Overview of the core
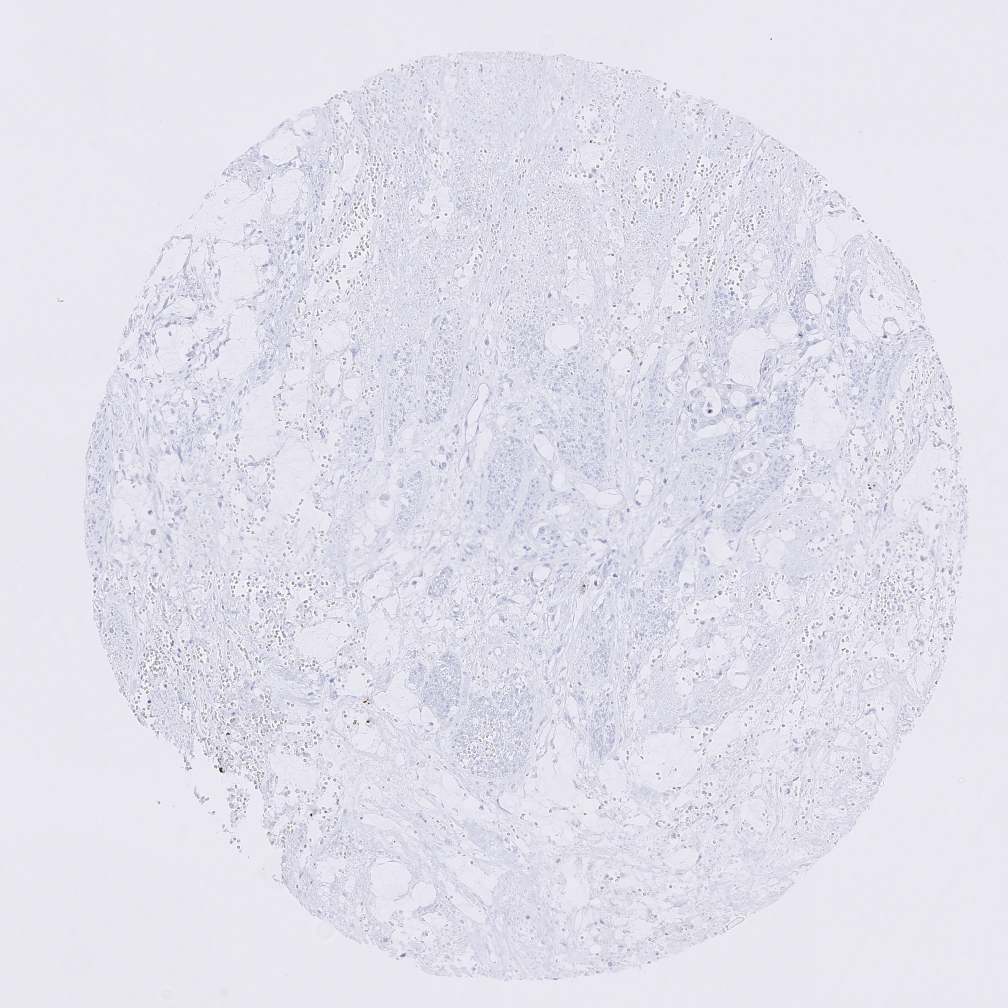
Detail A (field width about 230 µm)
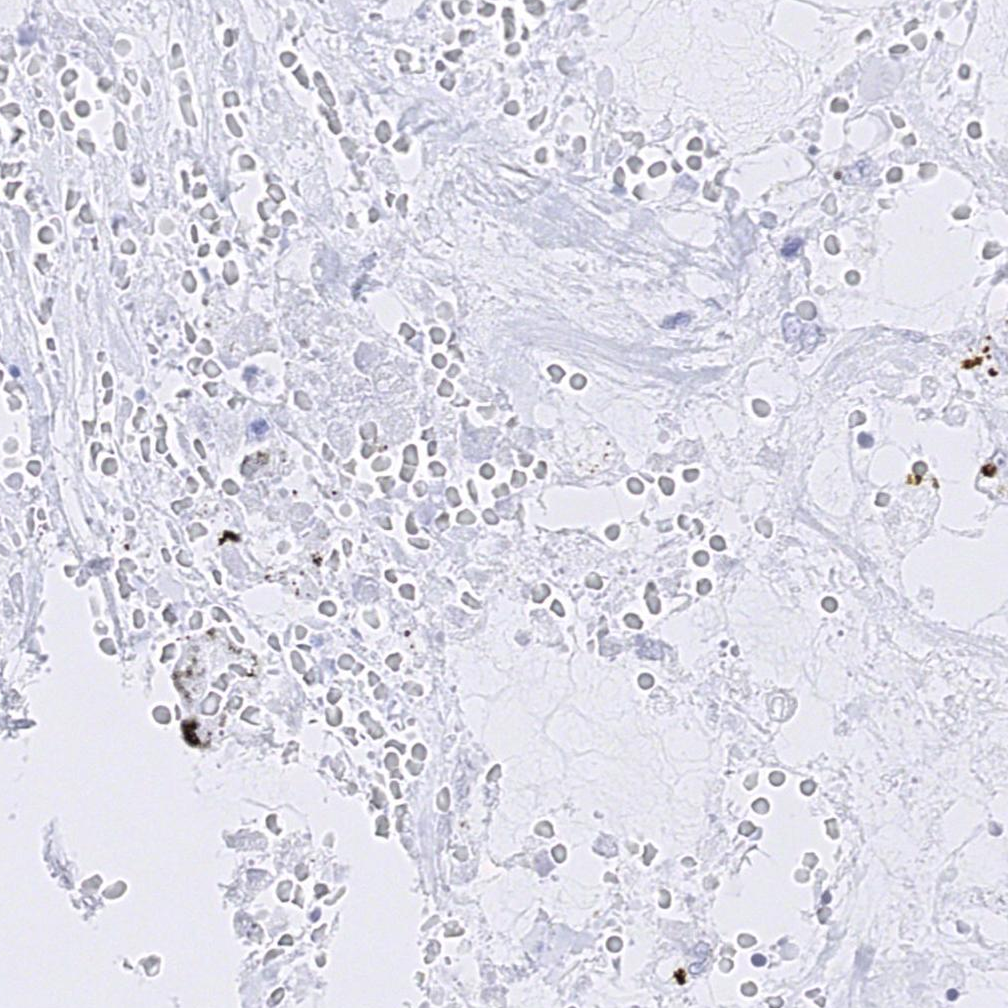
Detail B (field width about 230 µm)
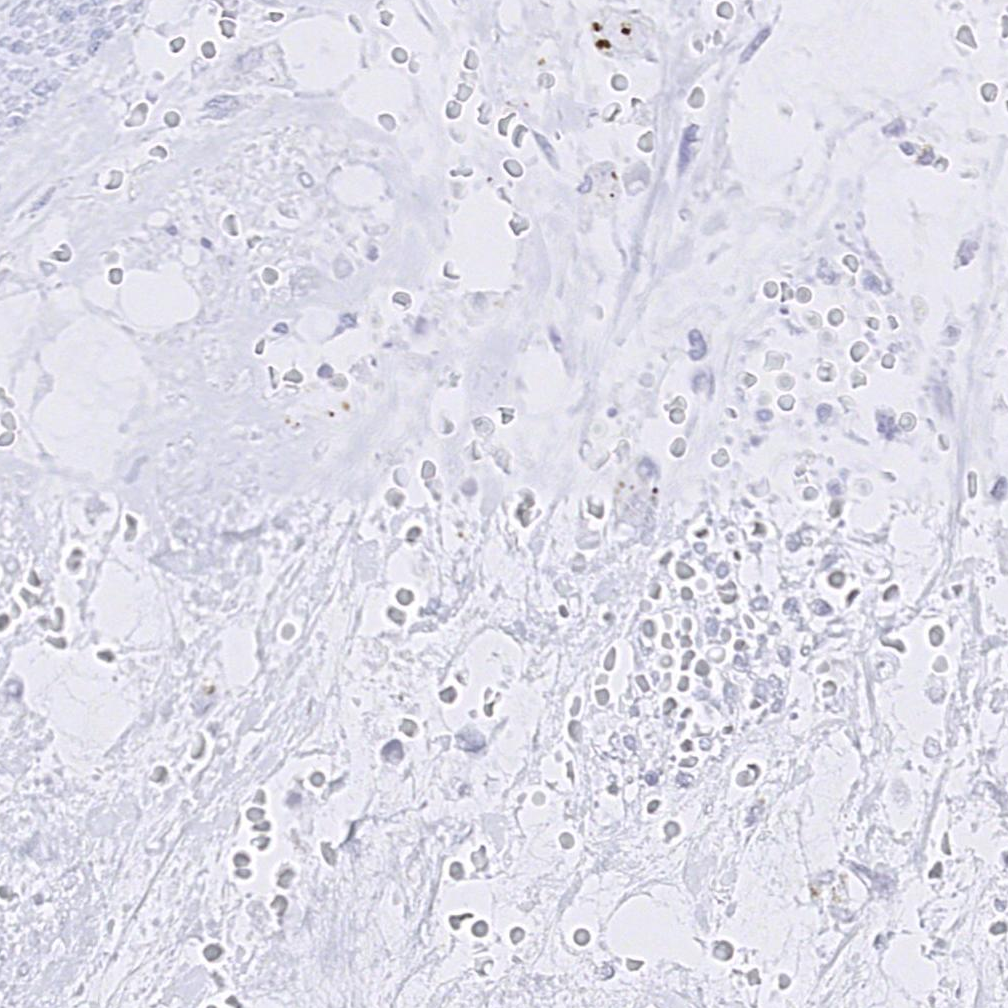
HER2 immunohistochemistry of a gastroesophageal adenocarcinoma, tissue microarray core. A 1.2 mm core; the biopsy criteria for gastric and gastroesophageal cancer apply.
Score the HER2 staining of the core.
IHC score: 0 (negative).